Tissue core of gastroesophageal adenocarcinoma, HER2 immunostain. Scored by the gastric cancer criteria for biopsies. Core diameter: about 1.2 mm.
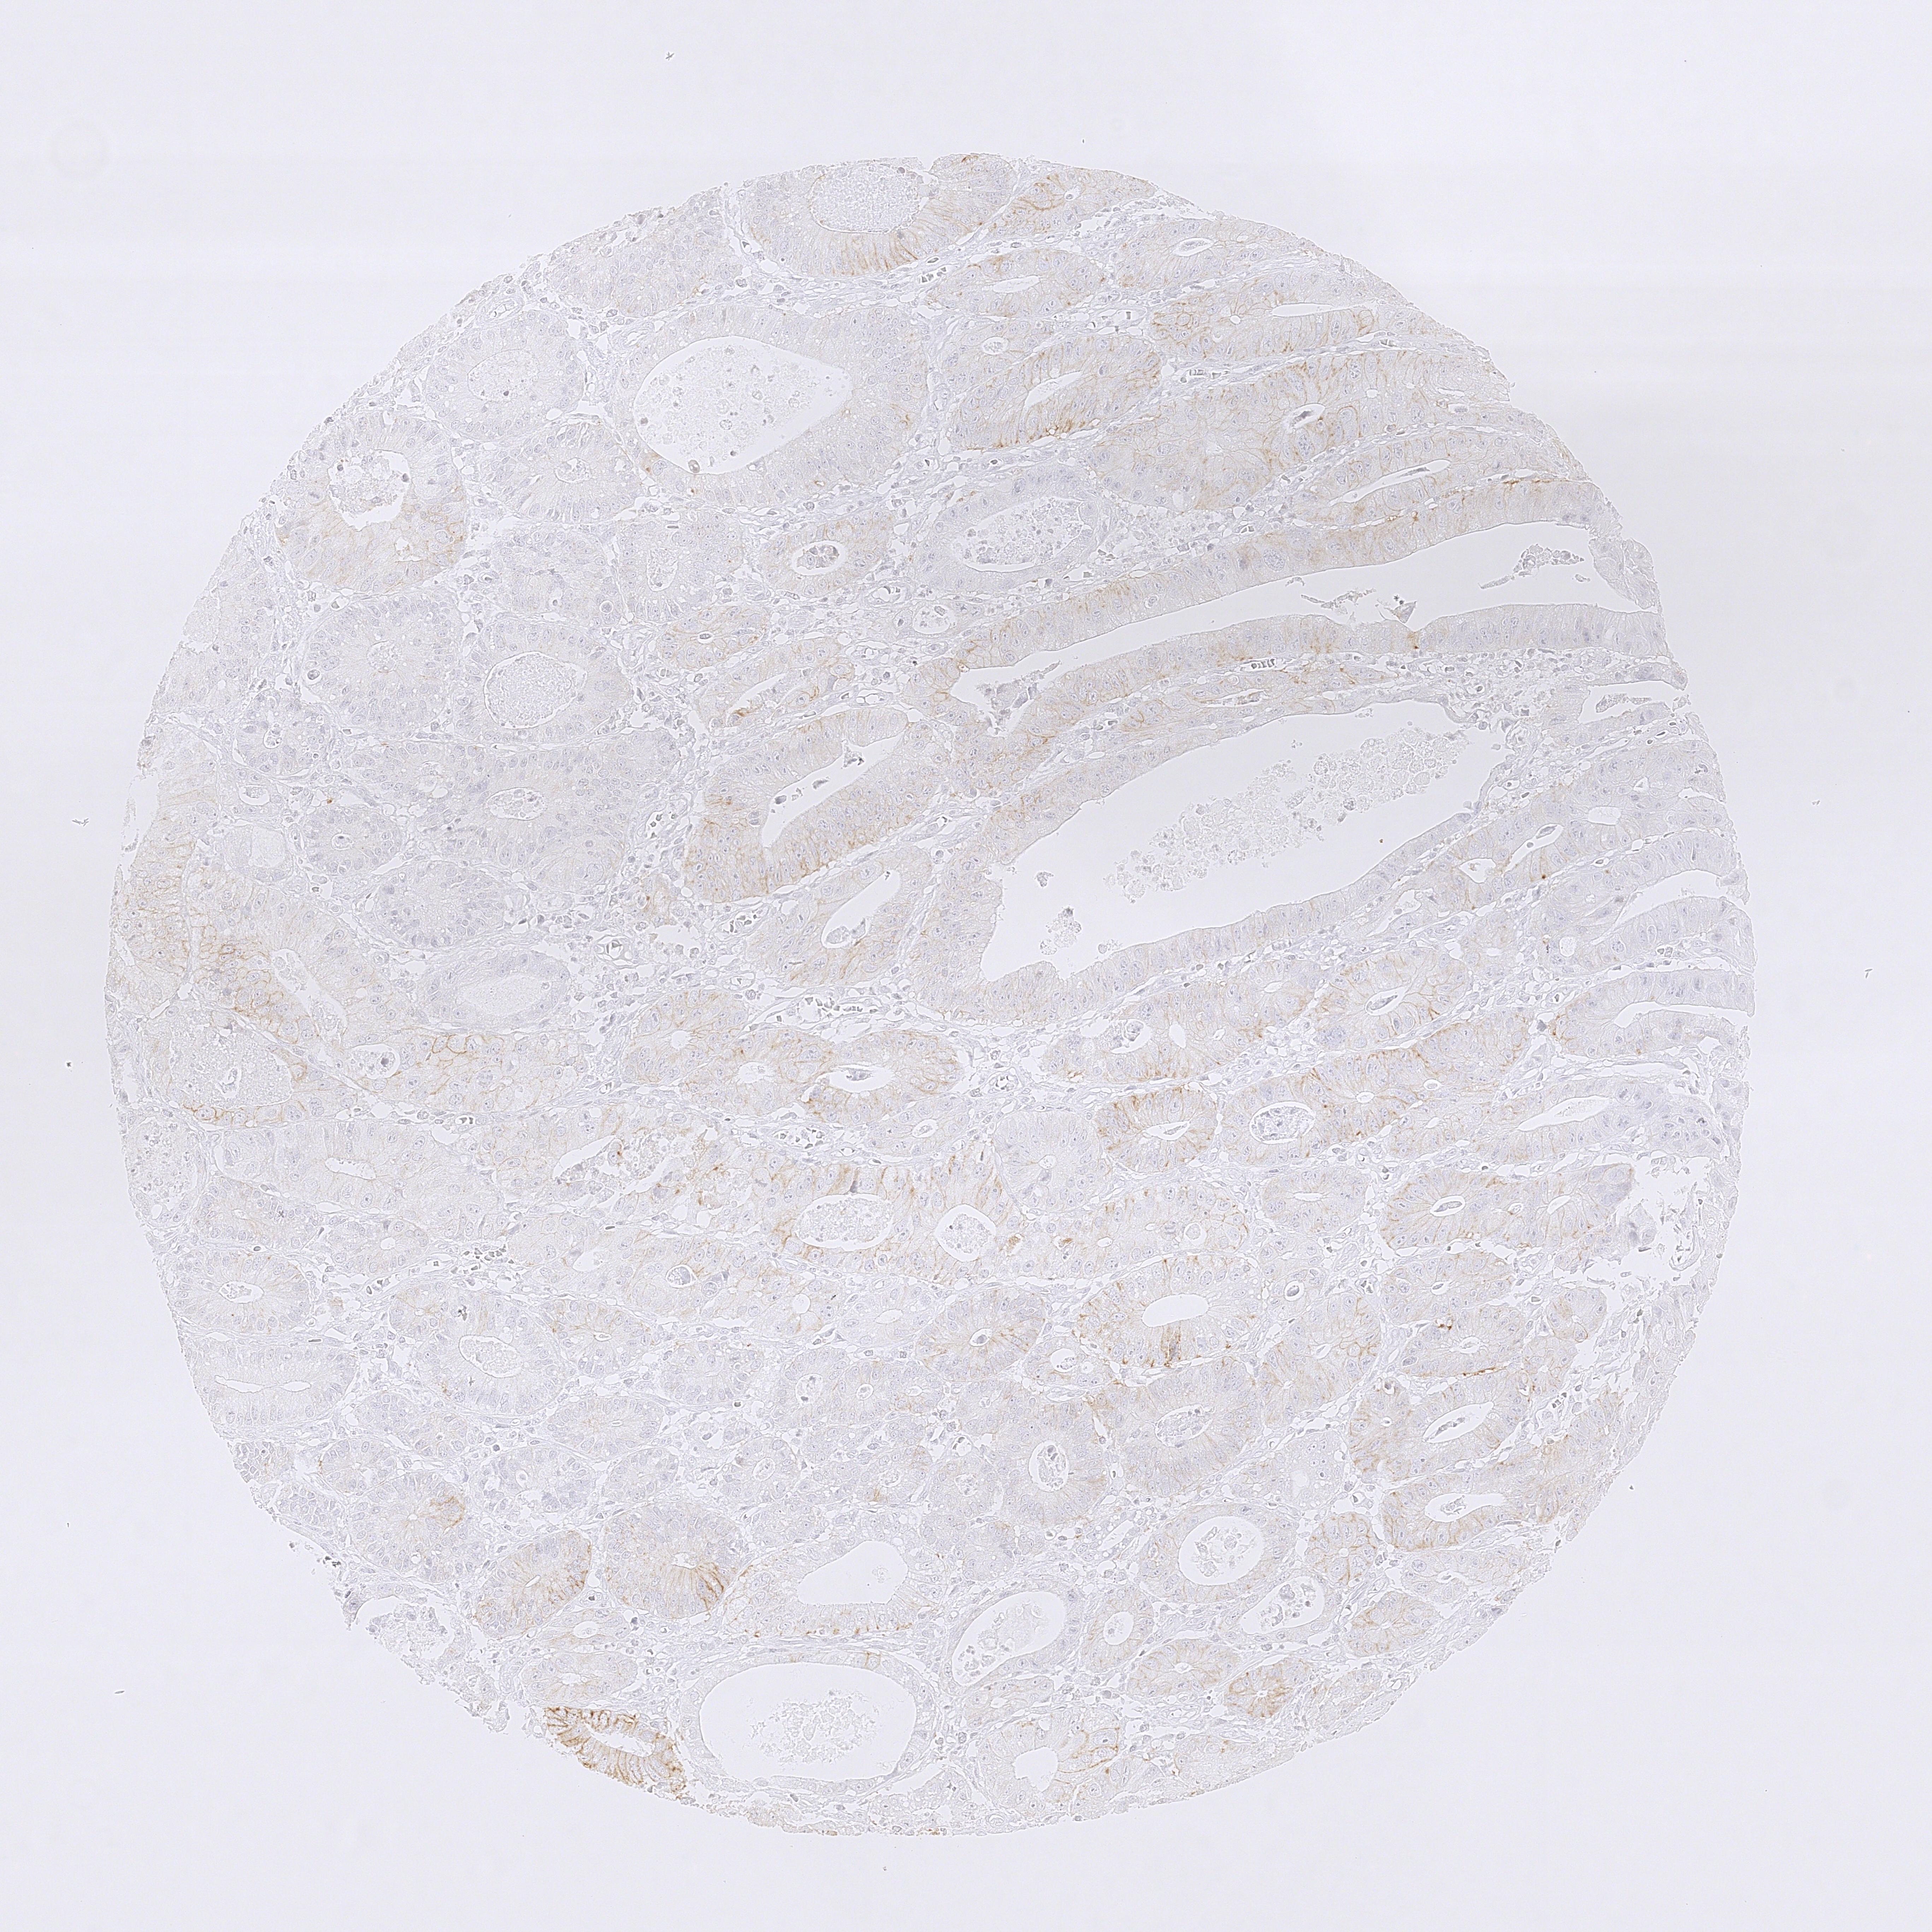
{"her2_score": "2+", "interpretation": "equivocal"}
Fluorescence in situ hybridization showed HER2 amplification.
The final HER2 status is positive.